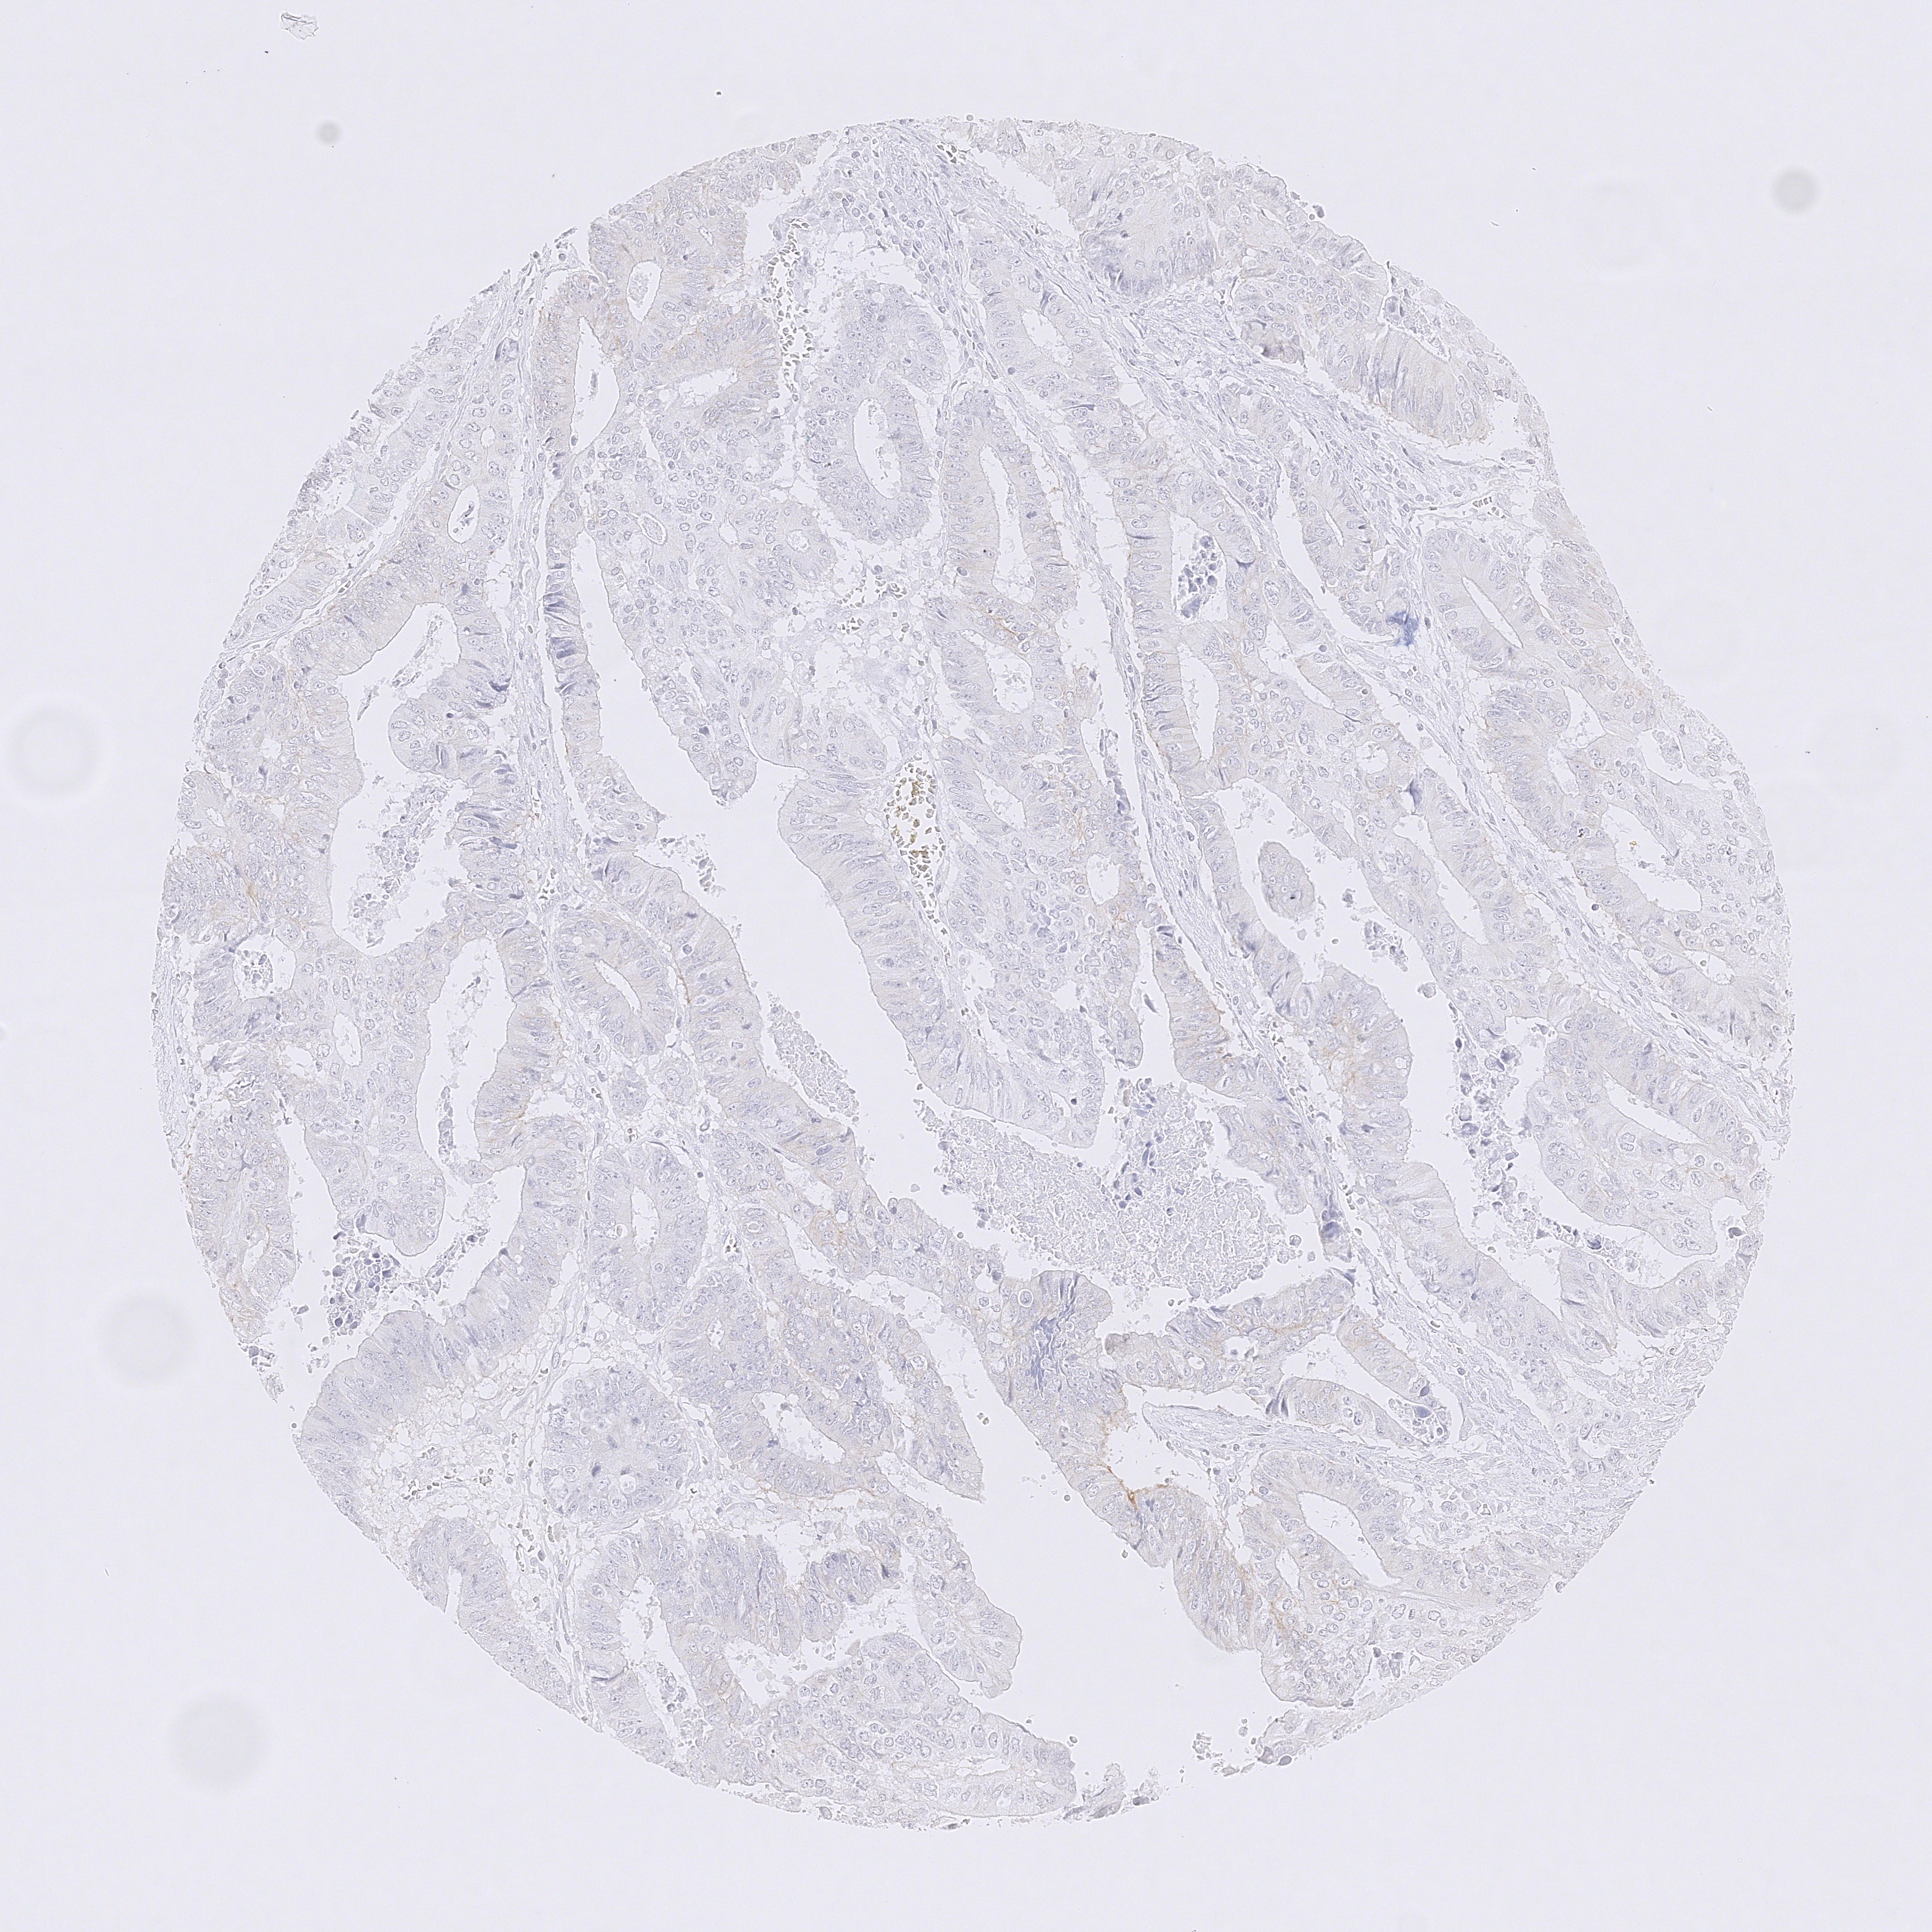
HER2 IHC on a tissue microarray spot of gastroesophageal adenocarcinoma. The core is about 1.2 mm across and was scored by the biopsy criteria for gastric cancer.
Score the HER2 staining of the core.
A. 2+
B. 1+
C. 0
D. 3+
C. 0